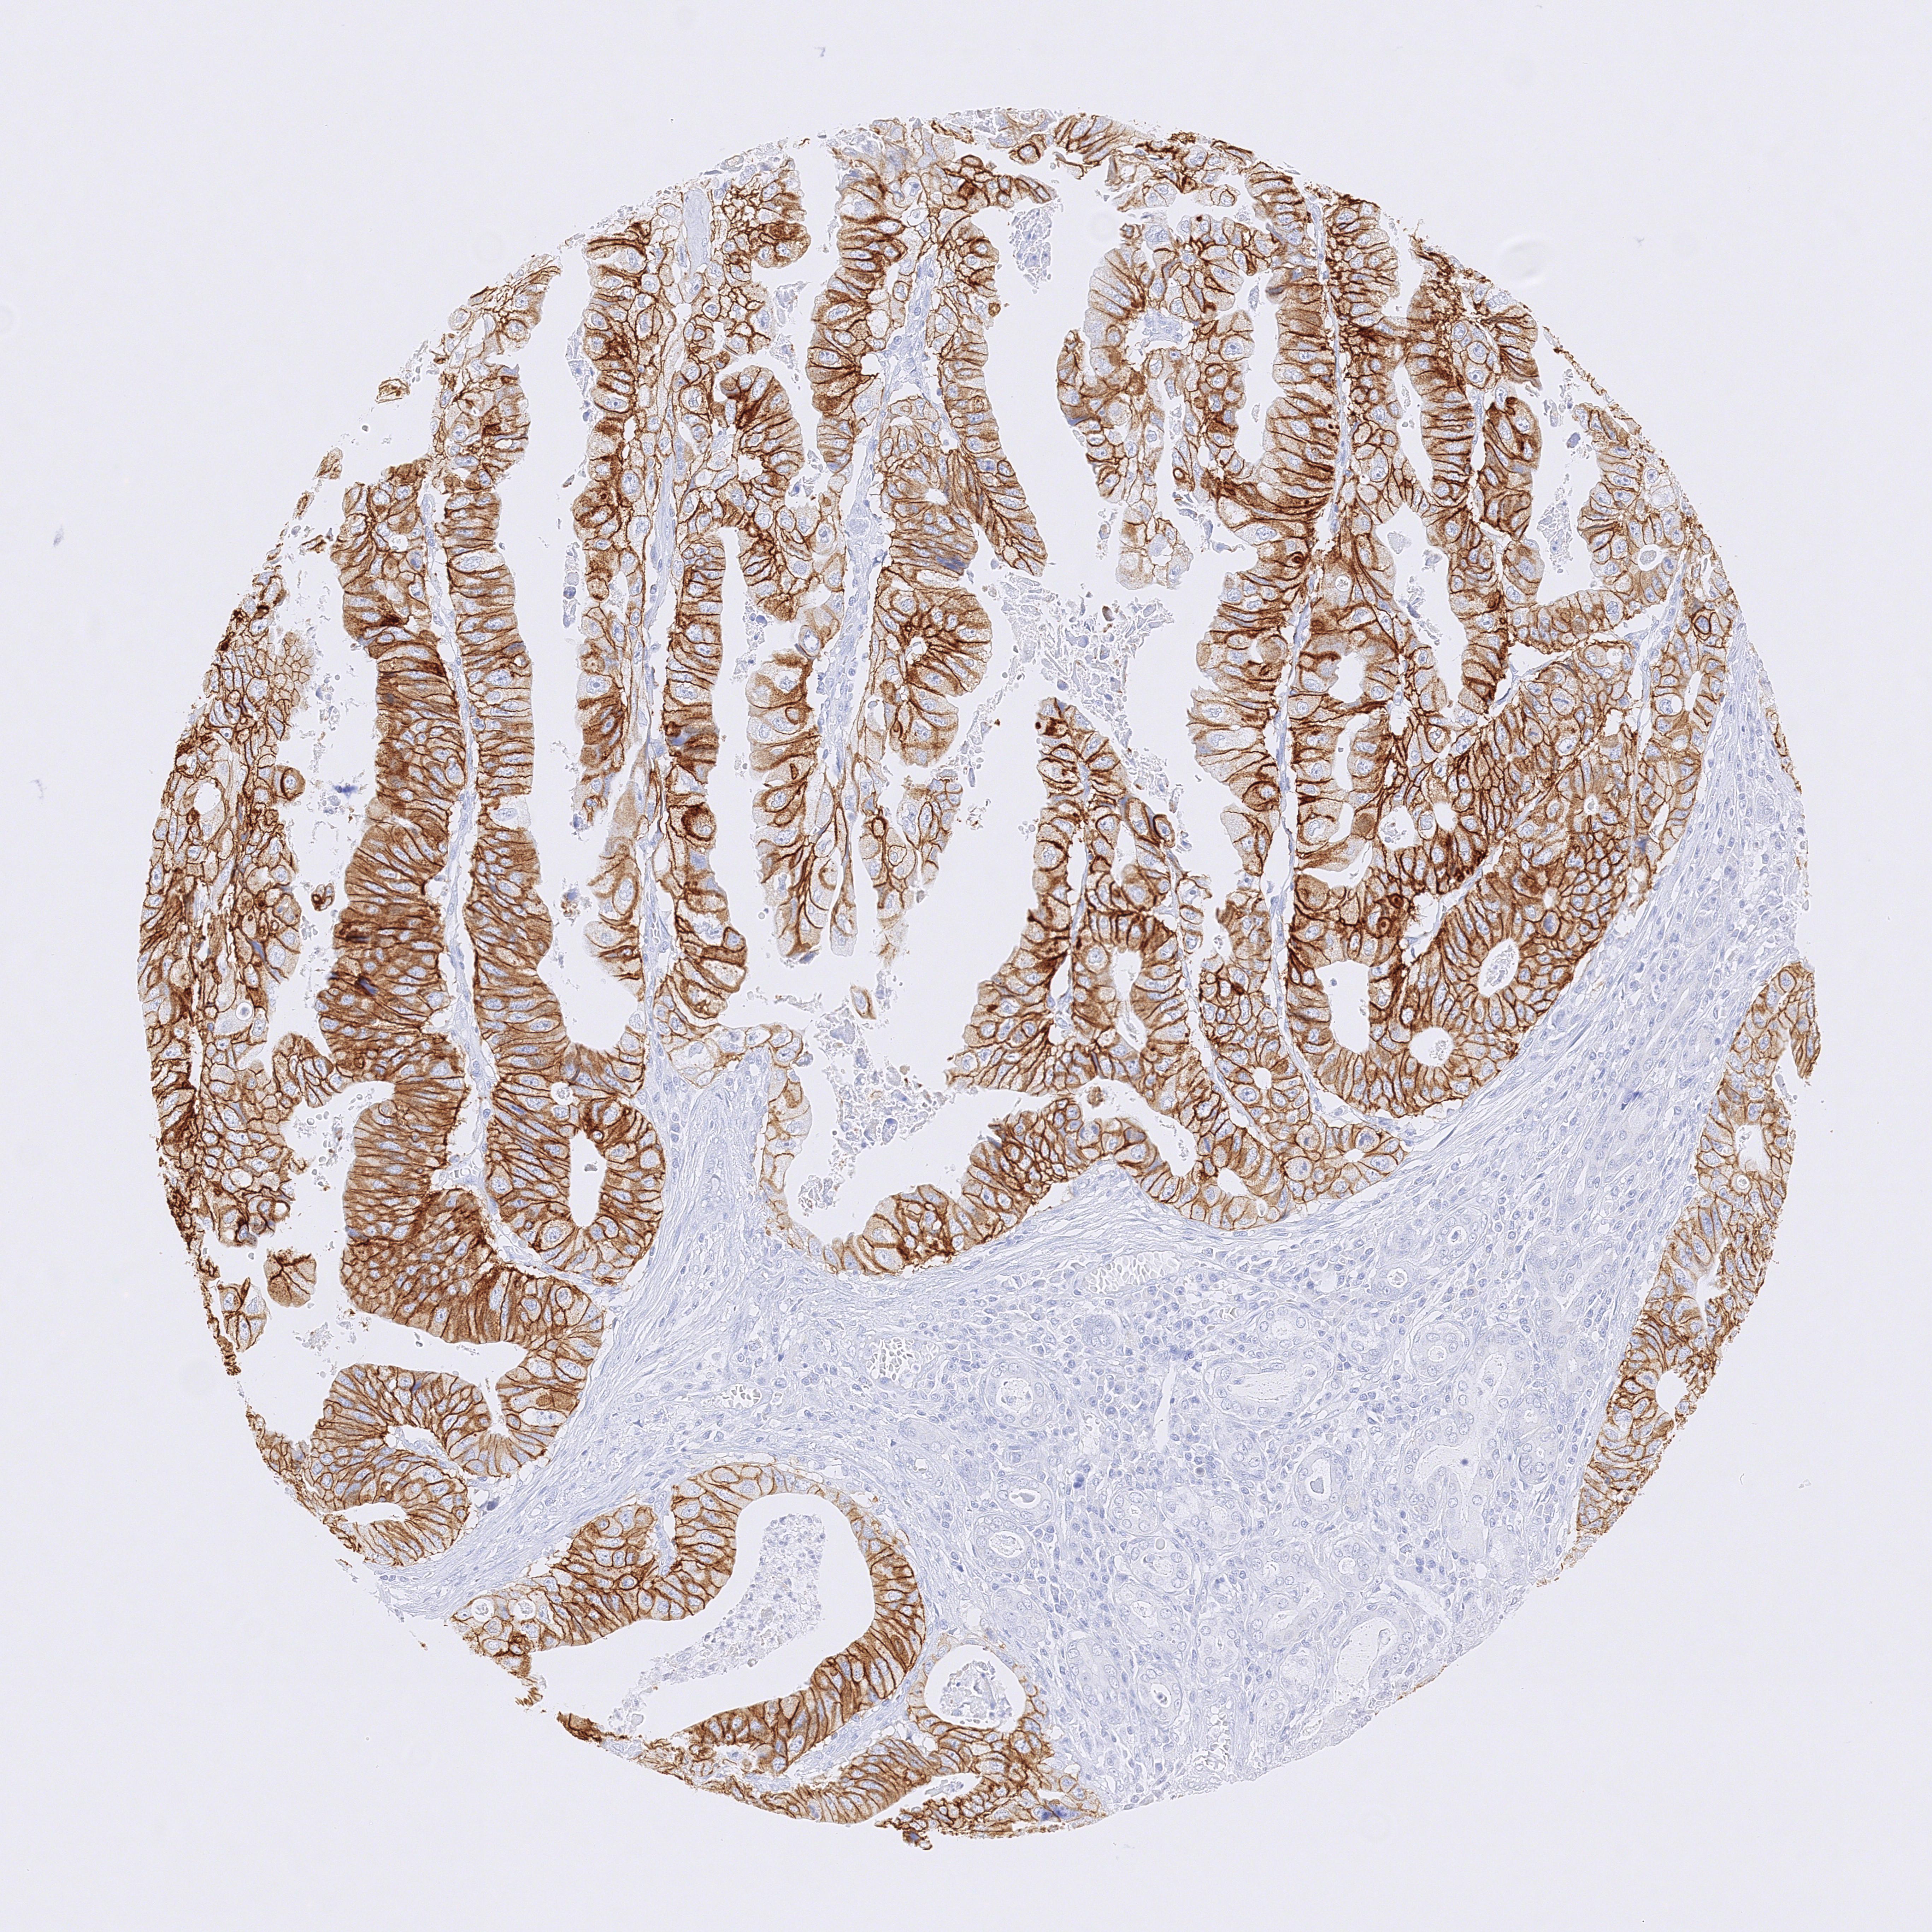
Tissue core of gastroesophageal adenocarcinoma, HER2 immunostain.
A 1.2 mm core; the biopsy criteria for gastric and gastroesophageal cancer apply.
HER2 IHC score: 3+
Interpretation: positive